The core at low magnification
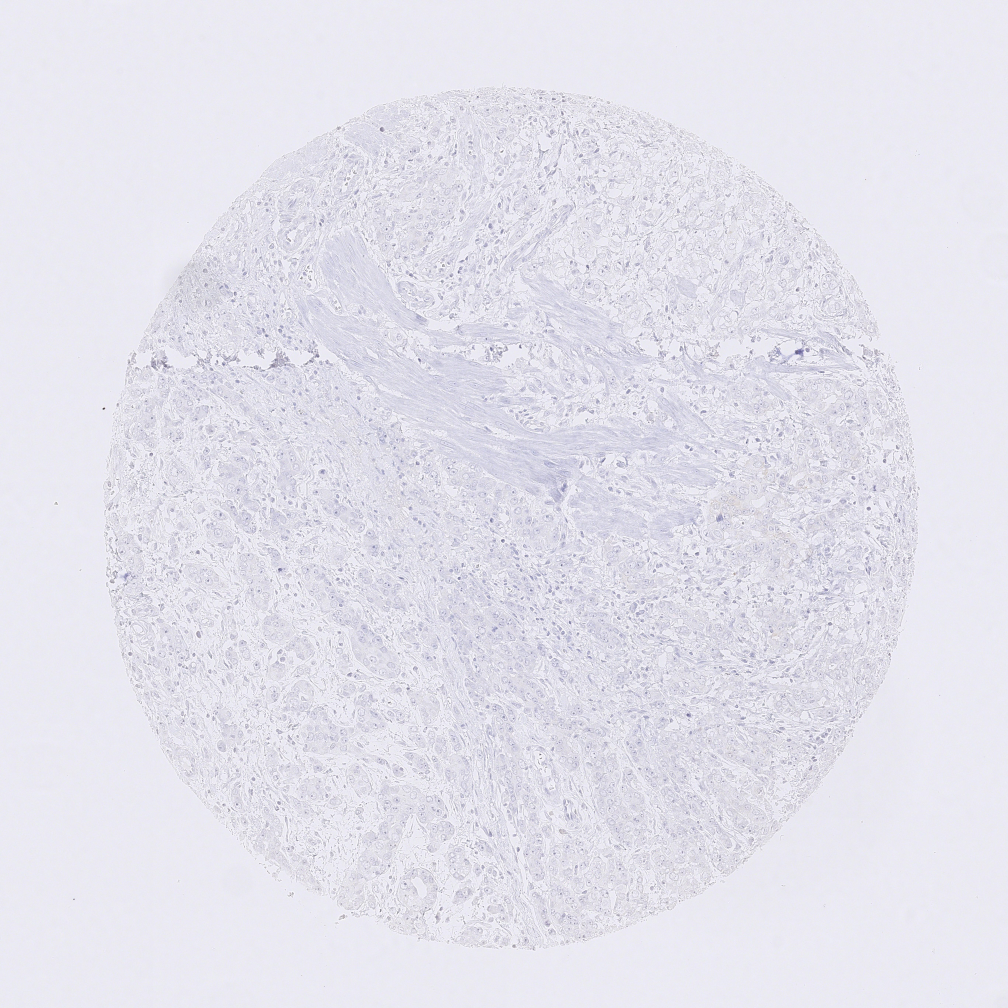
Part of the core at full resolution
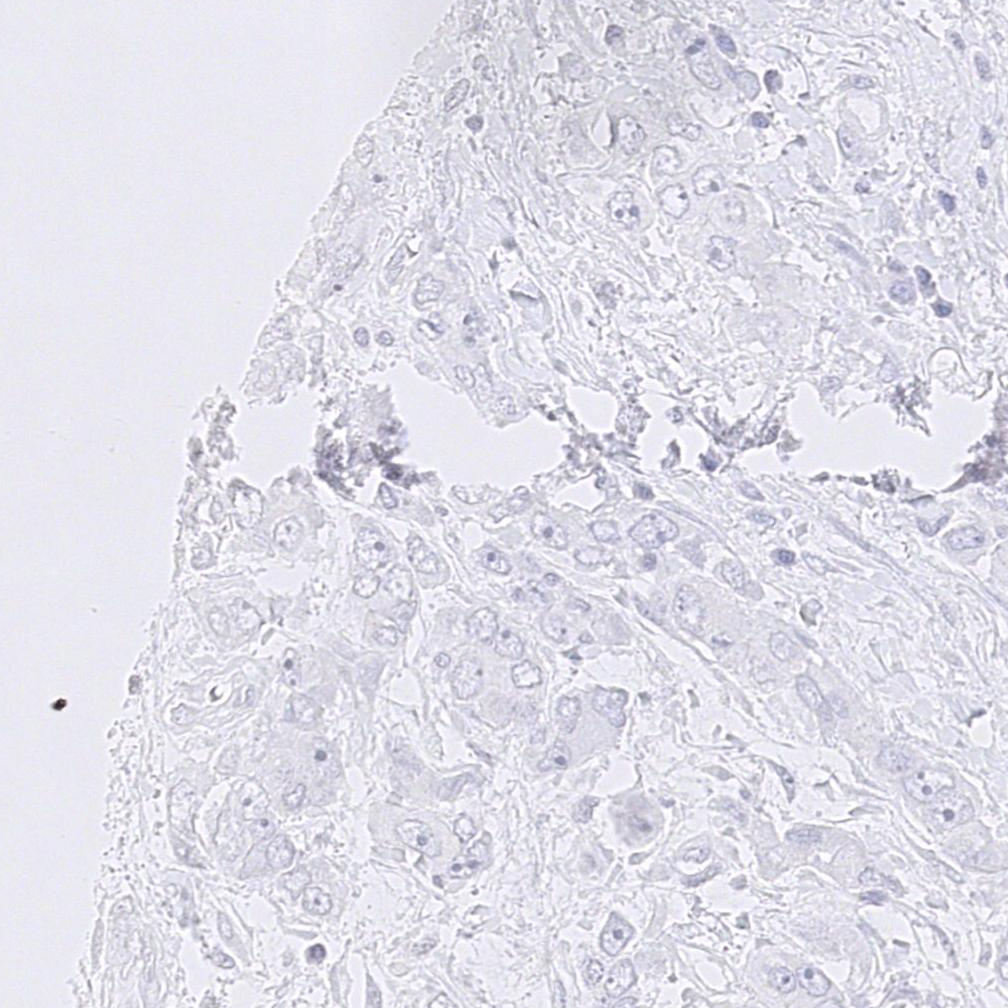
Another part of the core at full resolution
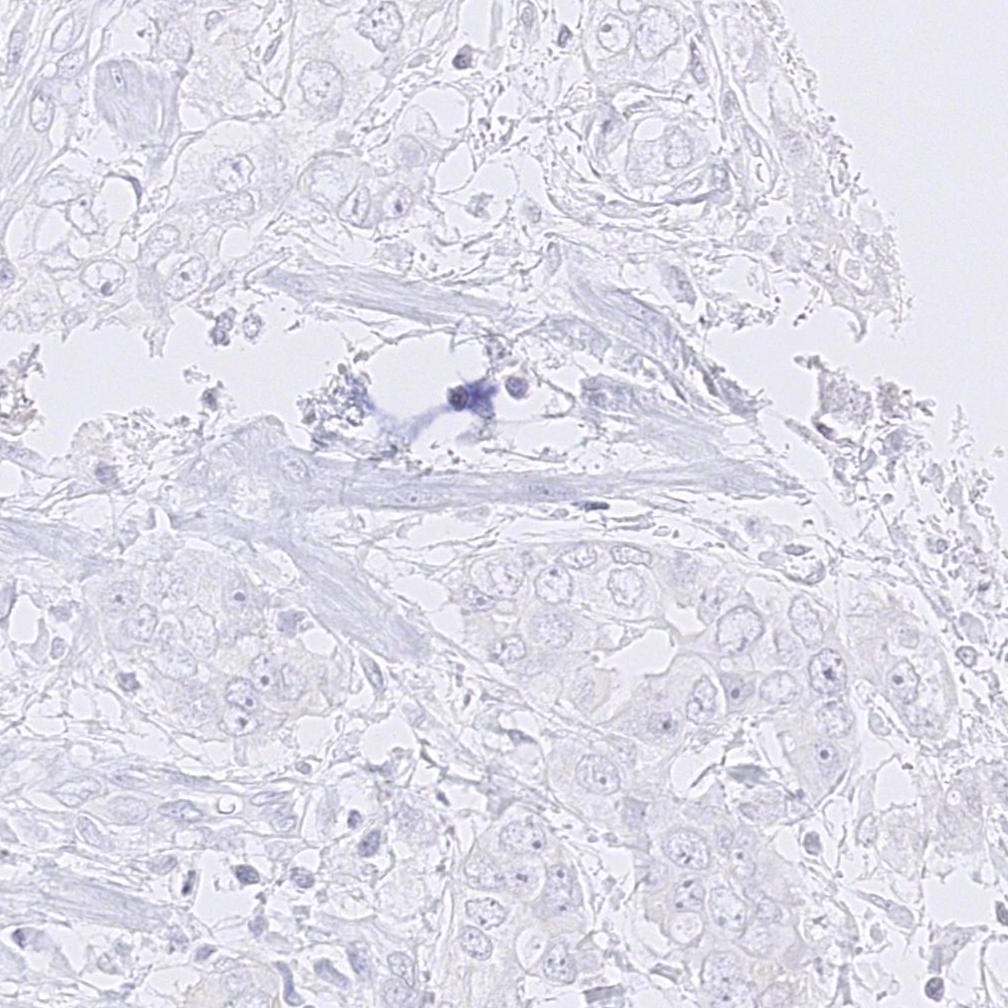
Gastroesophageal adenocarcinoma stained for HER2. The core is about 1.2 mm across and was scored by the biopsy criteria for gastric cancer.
Negative for HER2 by immunohistochemistry (score 0).